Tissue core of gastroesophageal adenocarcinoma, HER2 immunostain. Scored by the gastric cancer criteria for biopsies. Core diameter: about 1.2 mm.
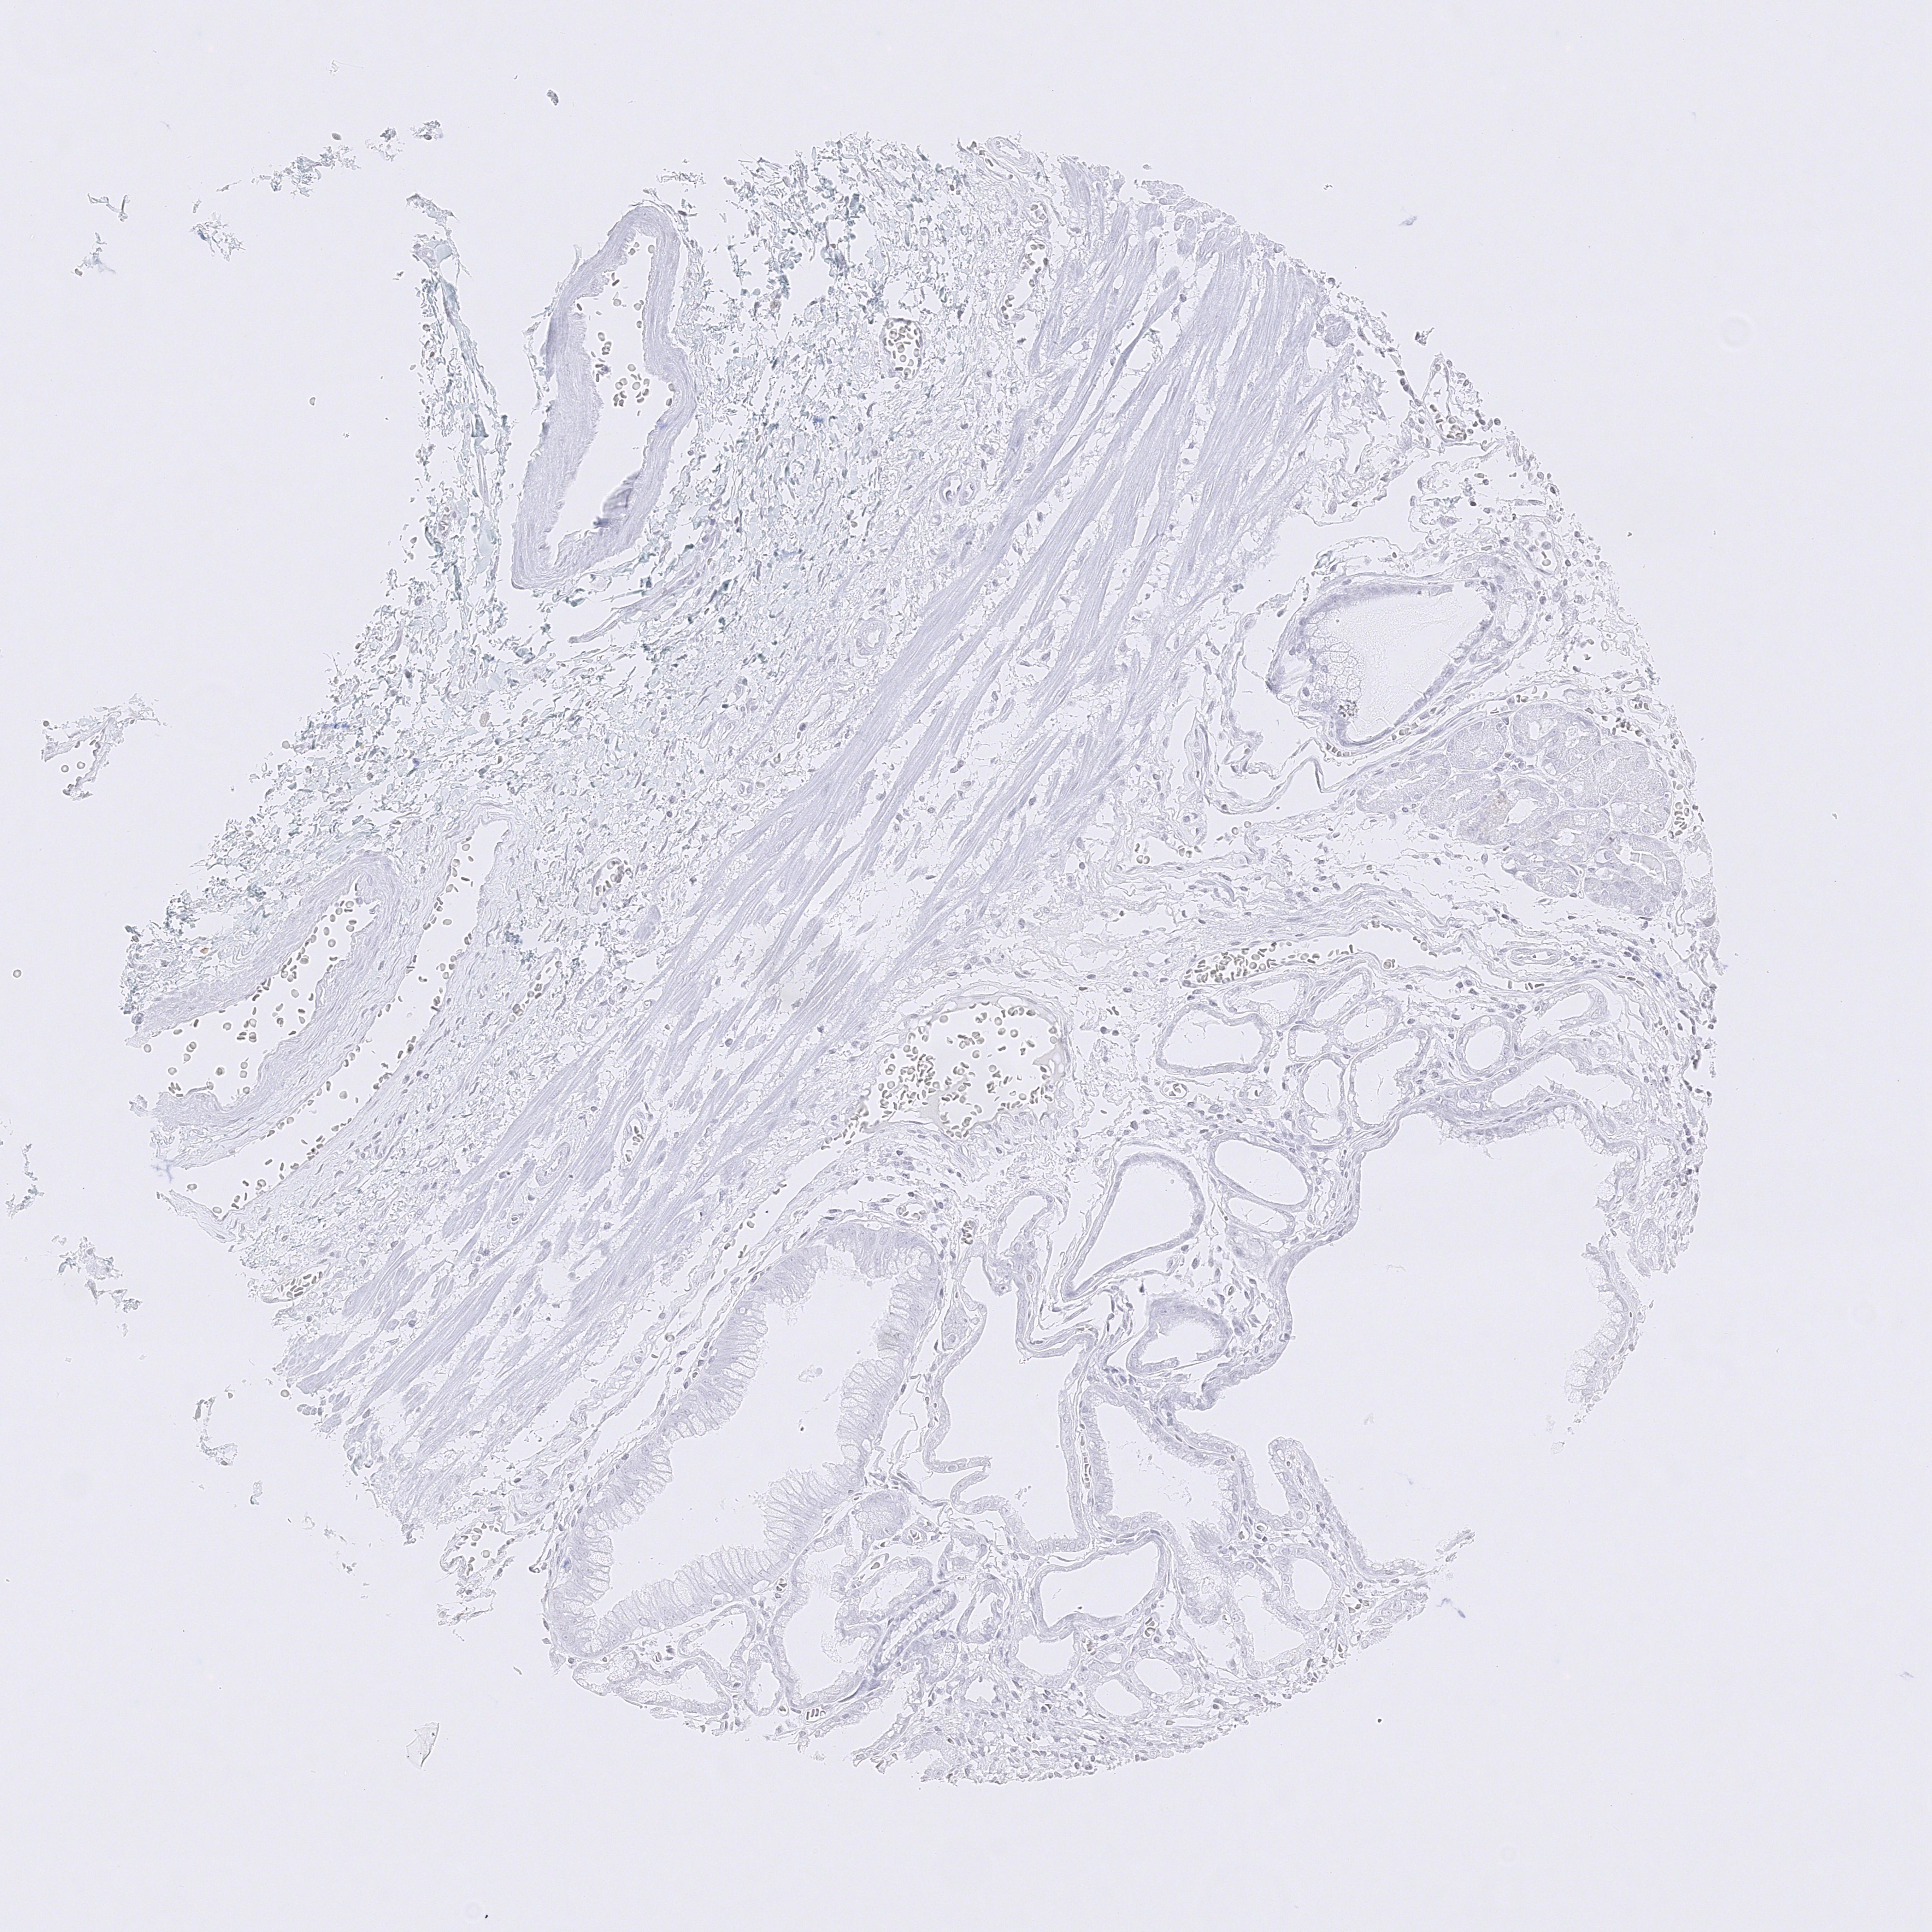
HER2 score: 0, negative. This score means no group of 5 or more tumor cells with membrane staining.